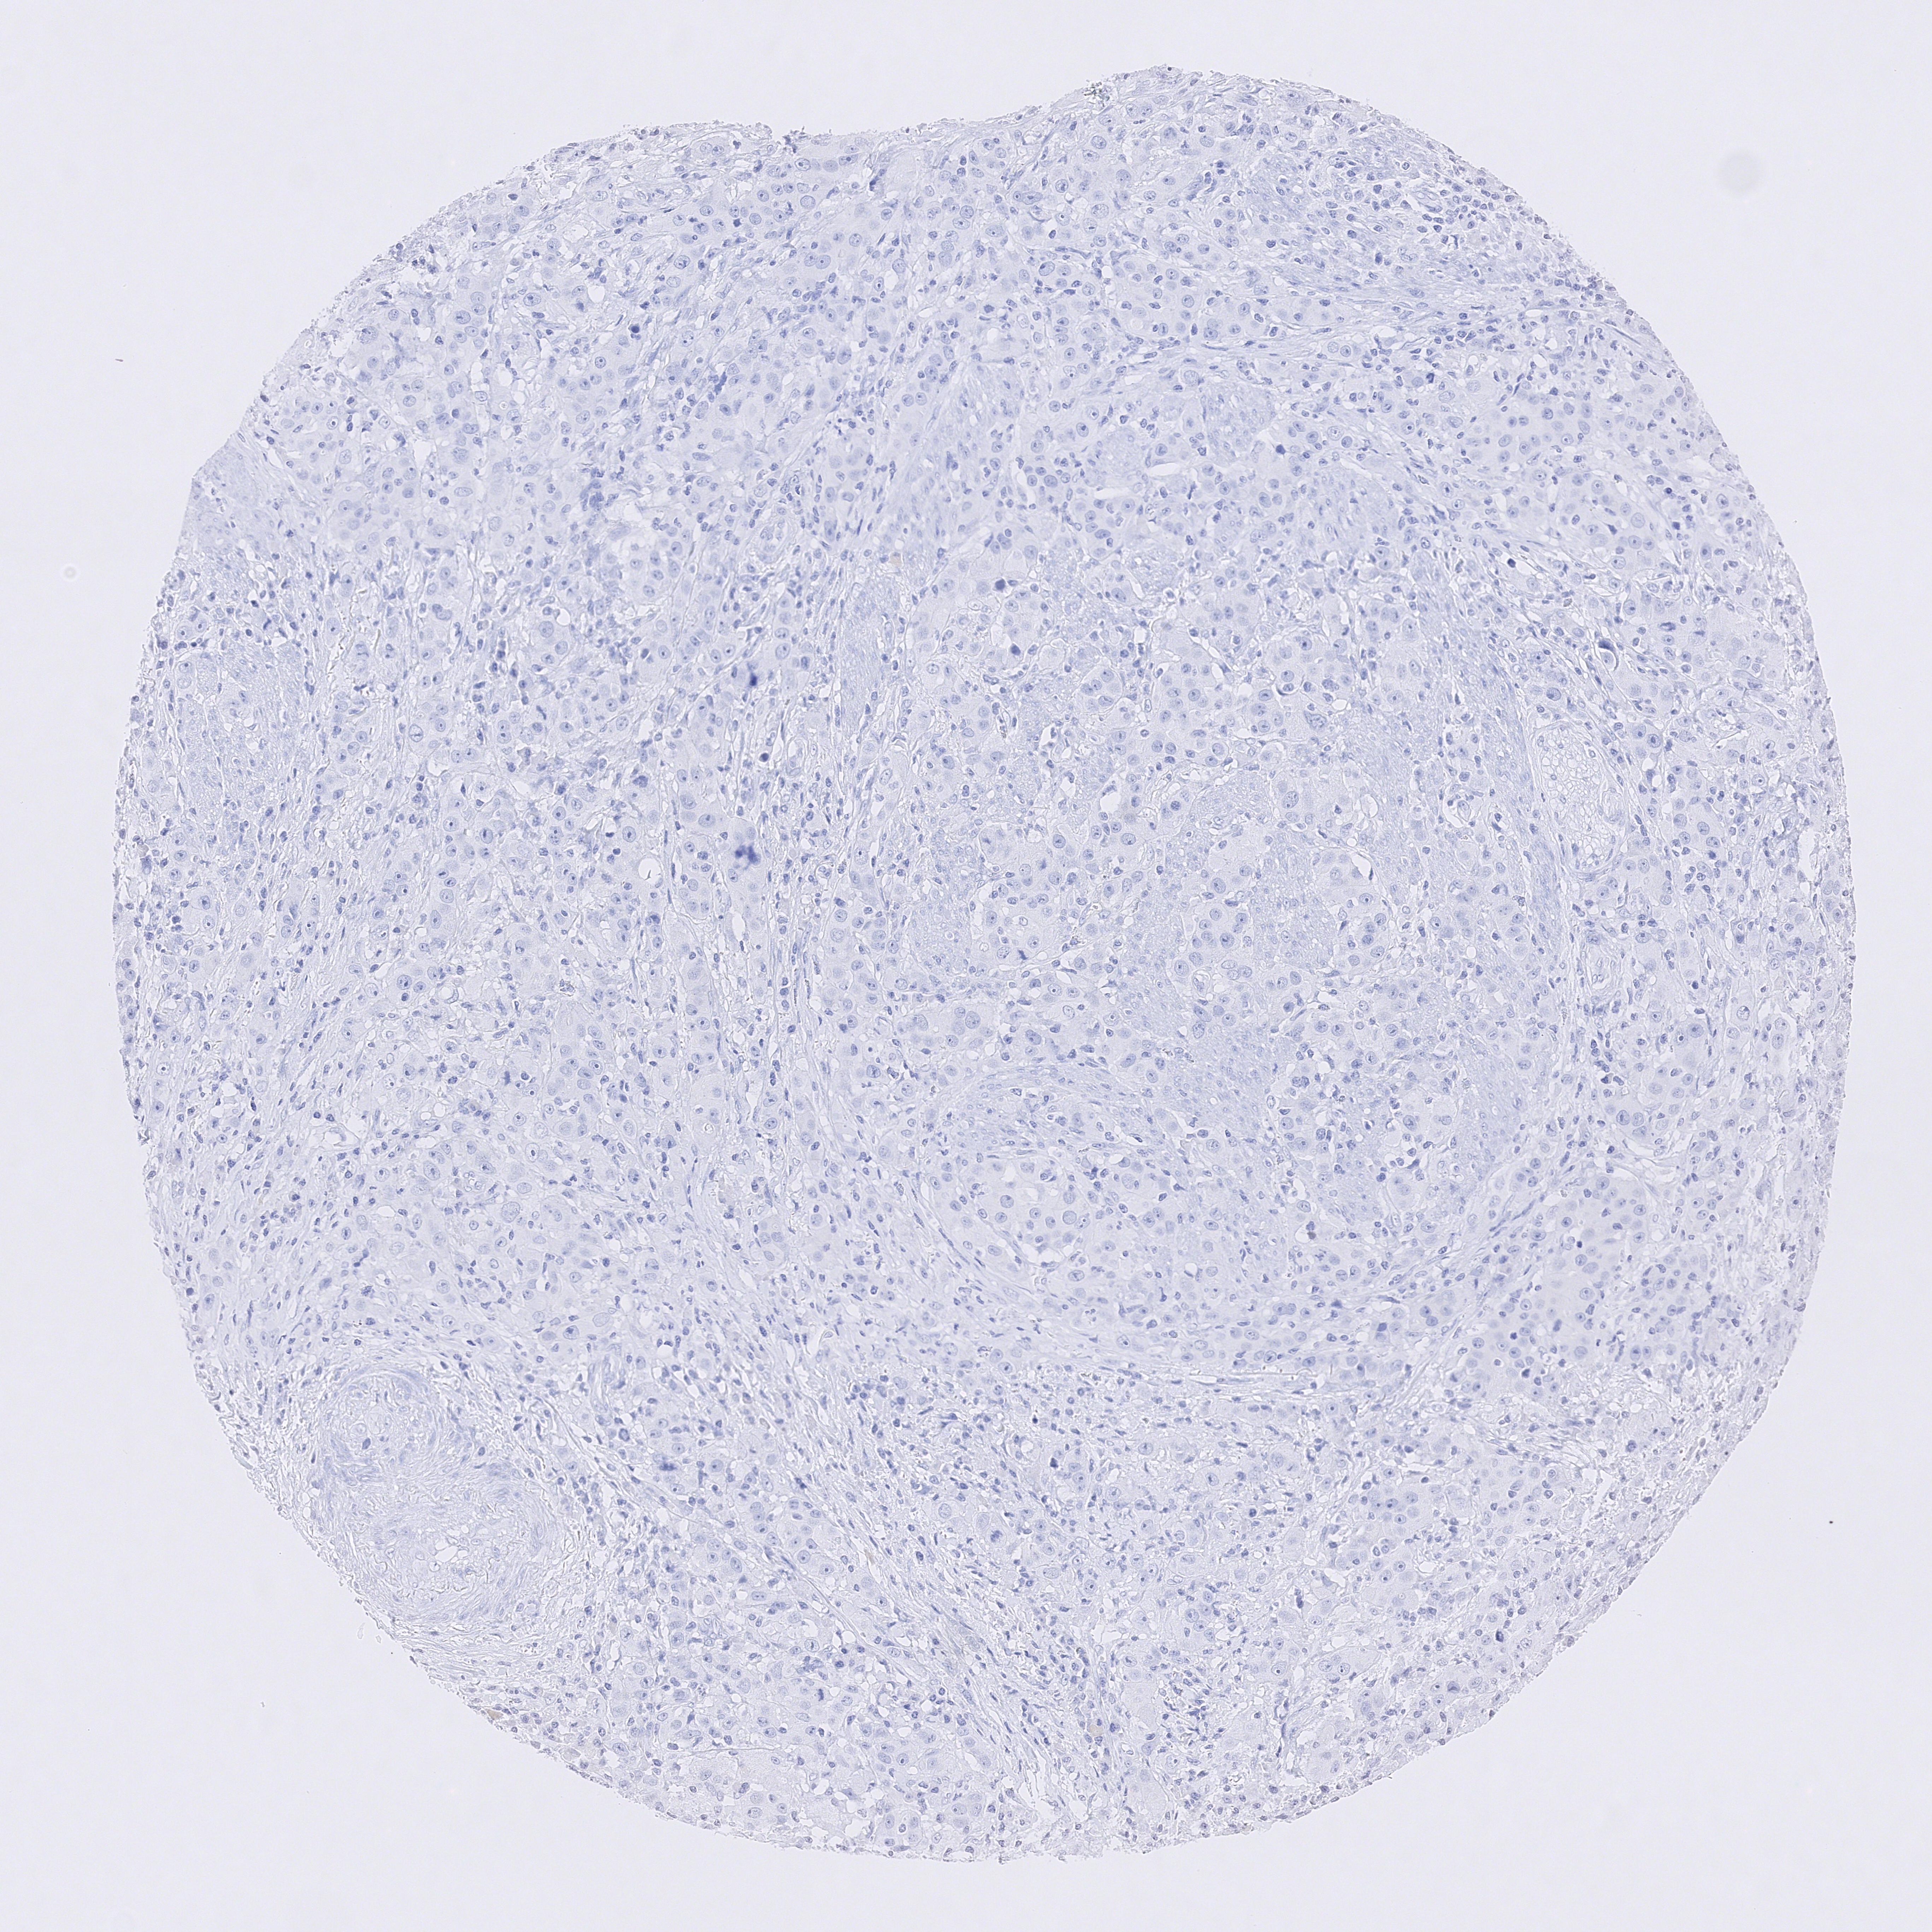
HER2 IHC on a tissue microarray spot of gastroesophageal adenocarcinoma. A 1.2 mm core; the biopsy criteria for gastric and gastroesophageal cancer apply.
HER2 IHC score: 0 (negative).